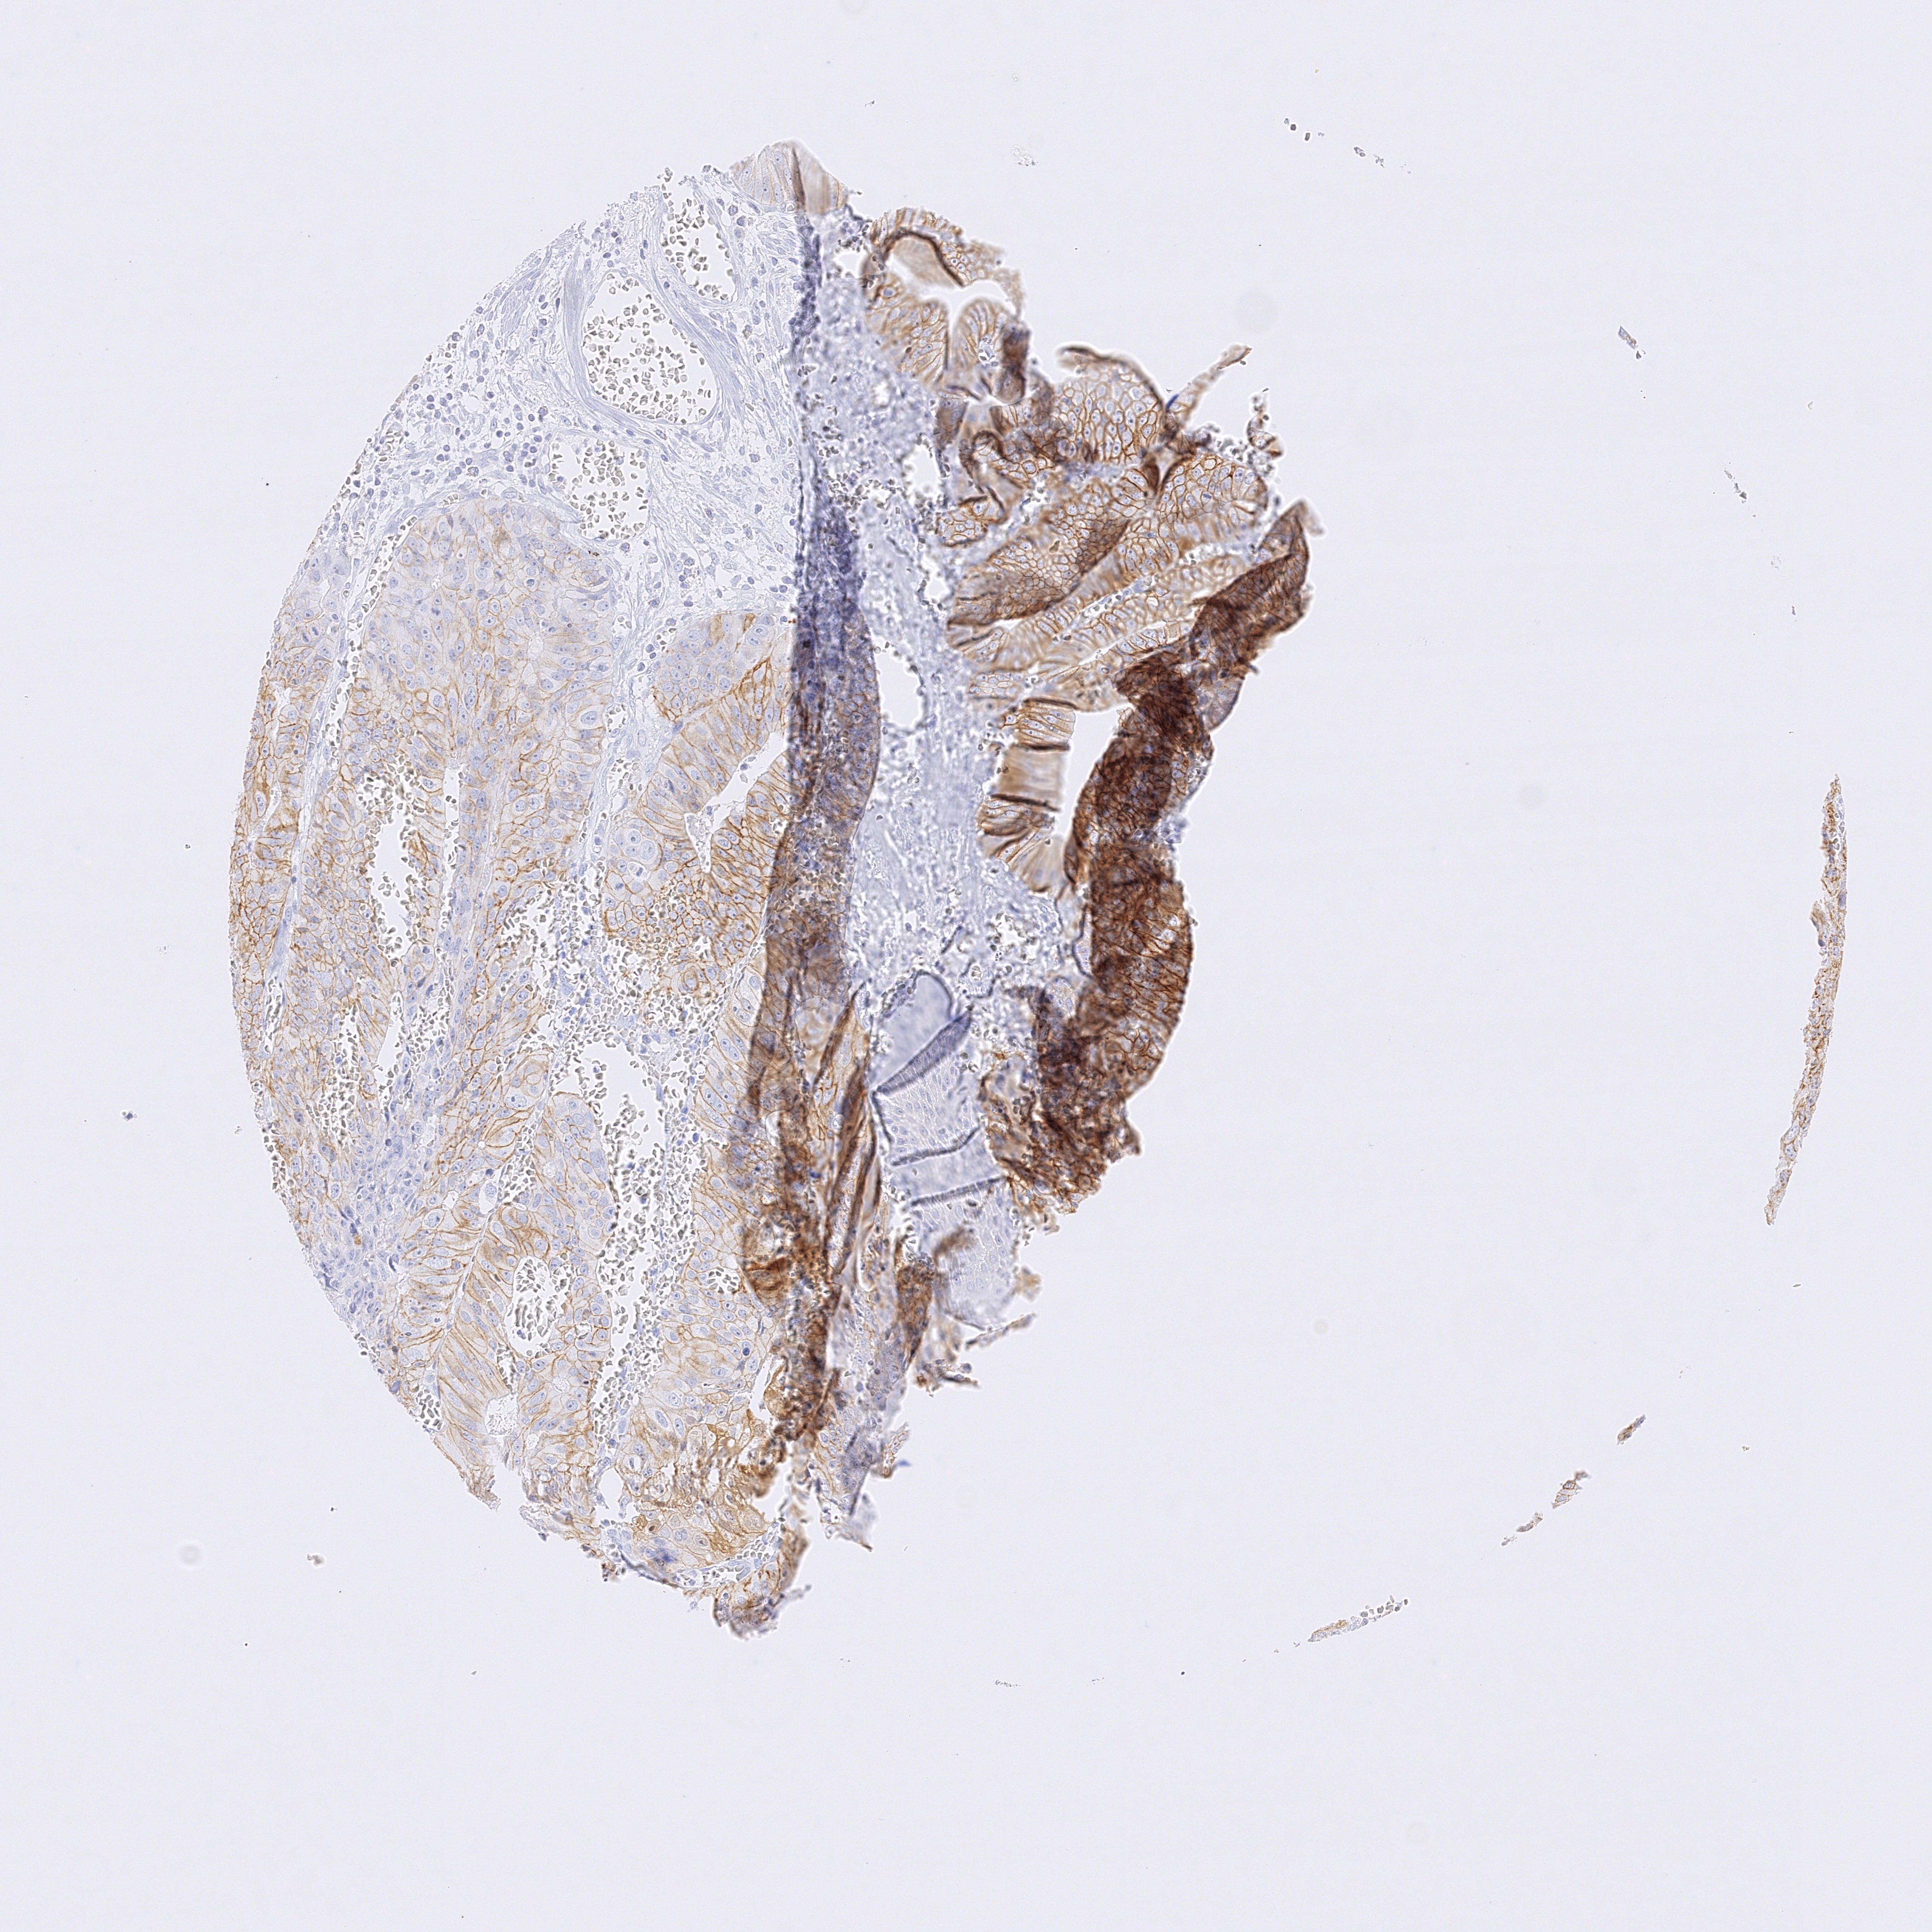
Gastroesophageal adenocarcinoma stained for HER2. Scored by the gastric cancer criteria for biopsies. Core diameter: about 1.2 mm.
HER2 IHC score 2+, equivocal.
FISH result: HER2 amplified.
IHC 2+ with this result gives a final HER2 status of positive.